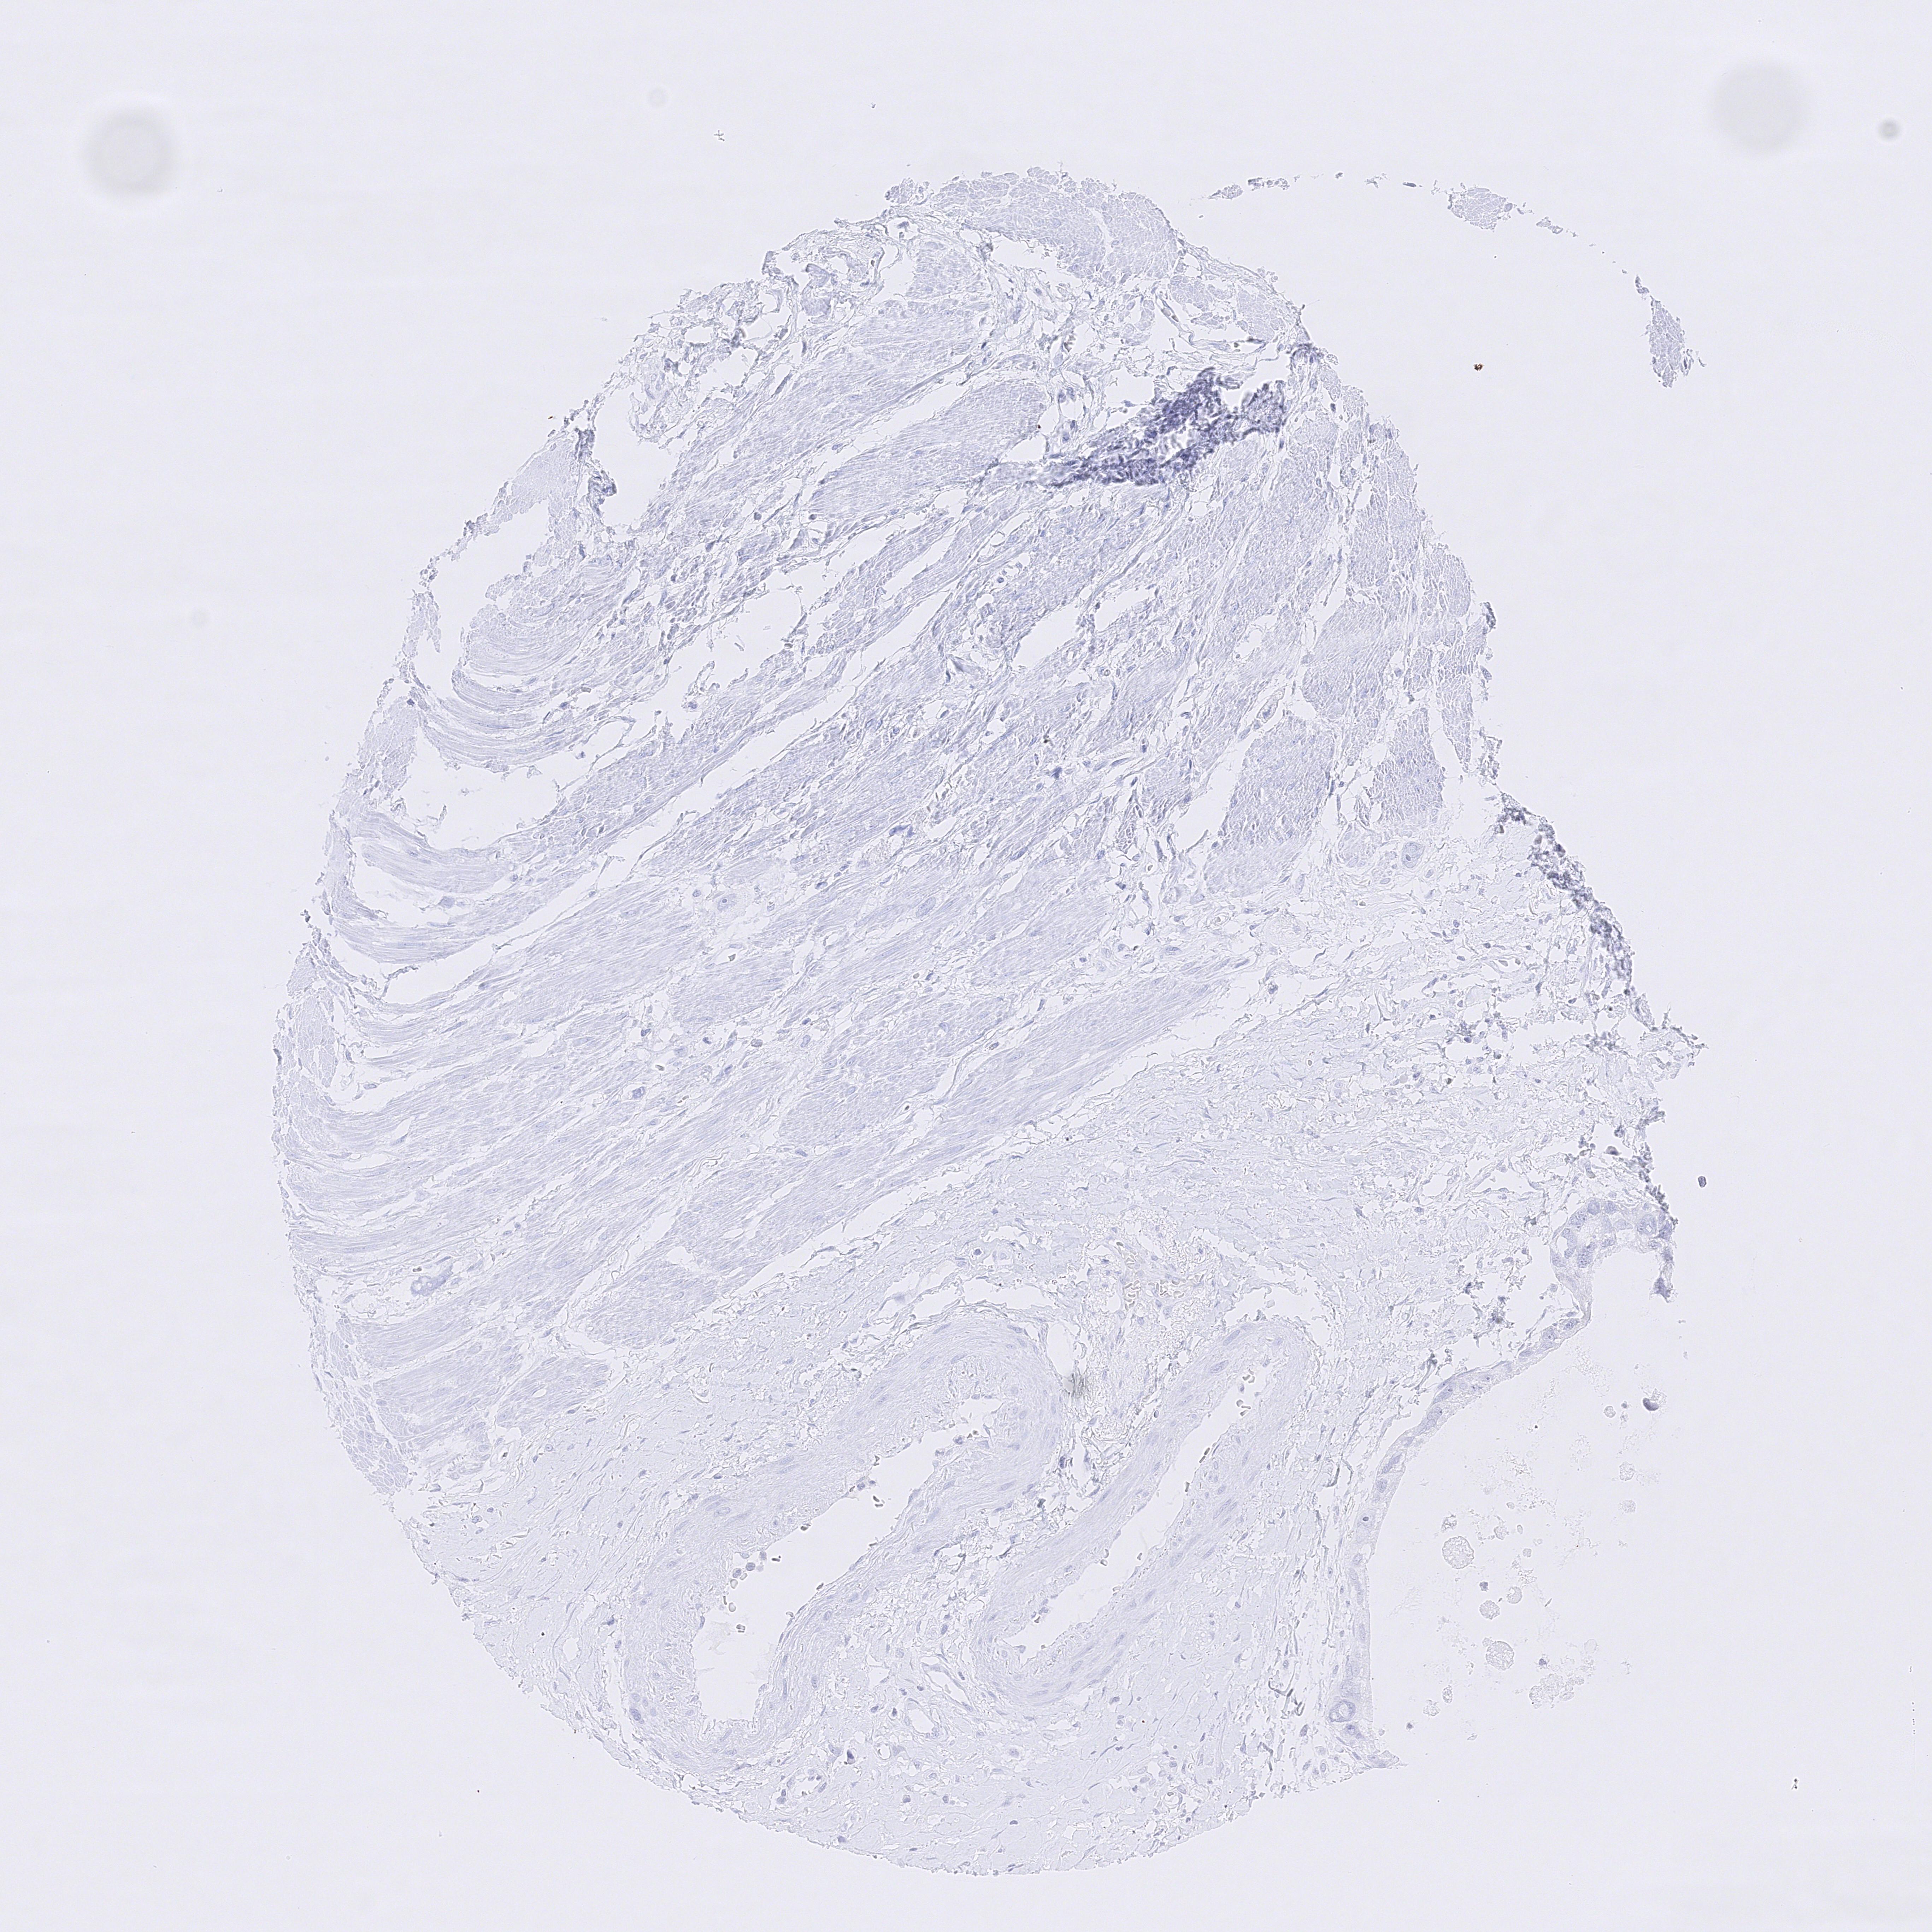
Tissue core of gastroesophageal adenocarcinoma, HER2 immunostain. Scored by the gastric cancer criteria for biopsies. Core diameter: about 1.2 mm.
HER2 IHC score: 0
Interpretation: negative